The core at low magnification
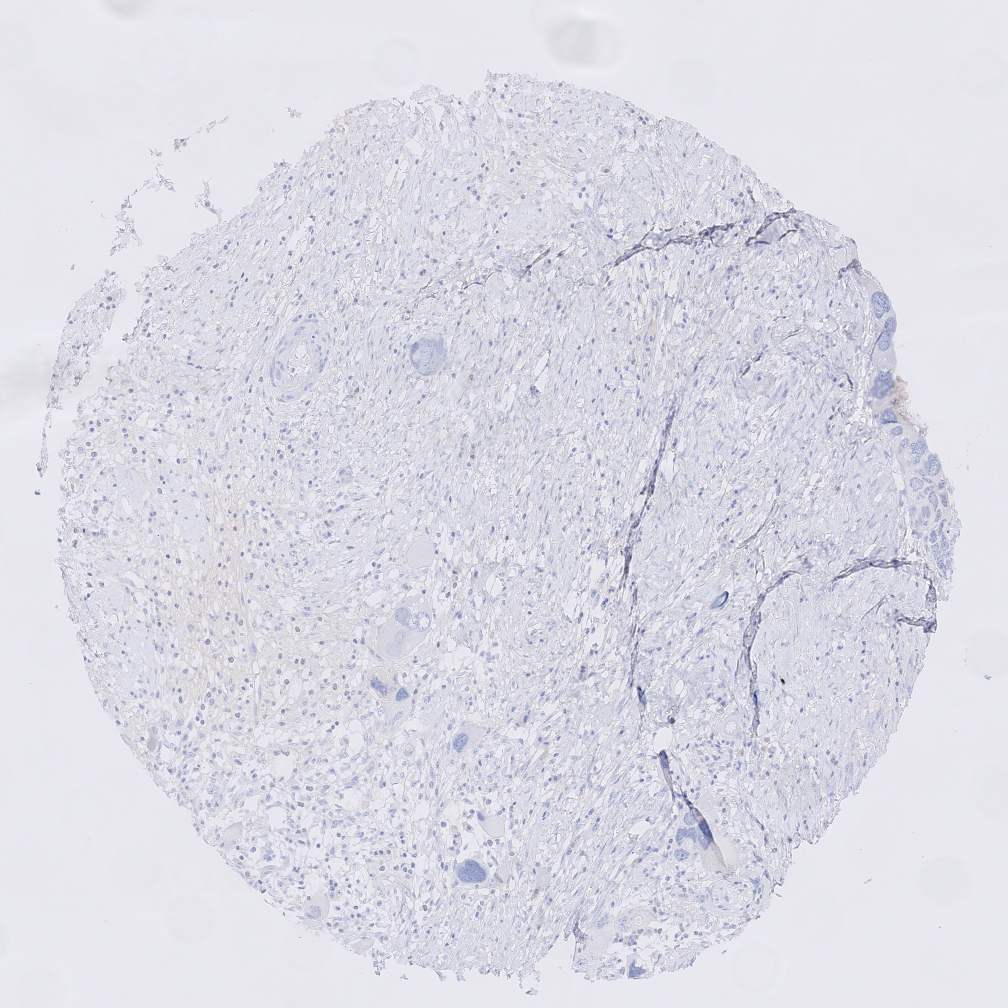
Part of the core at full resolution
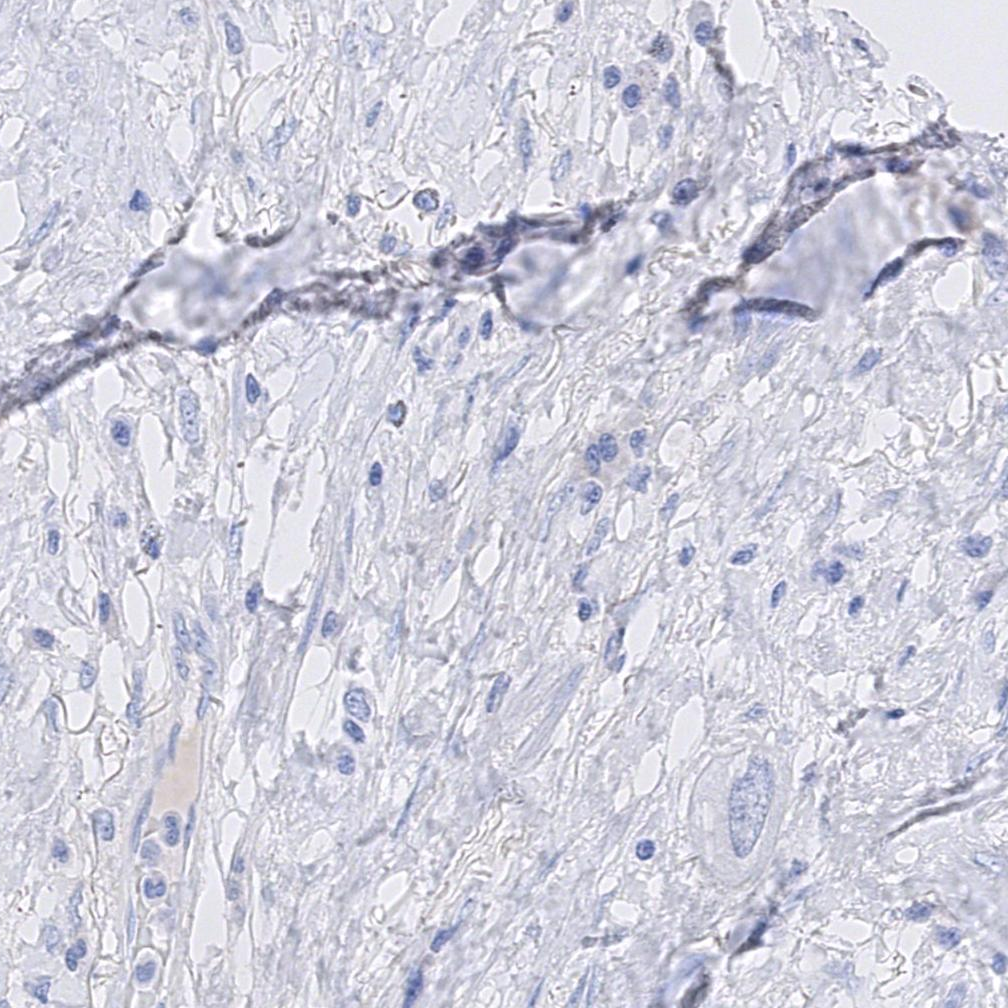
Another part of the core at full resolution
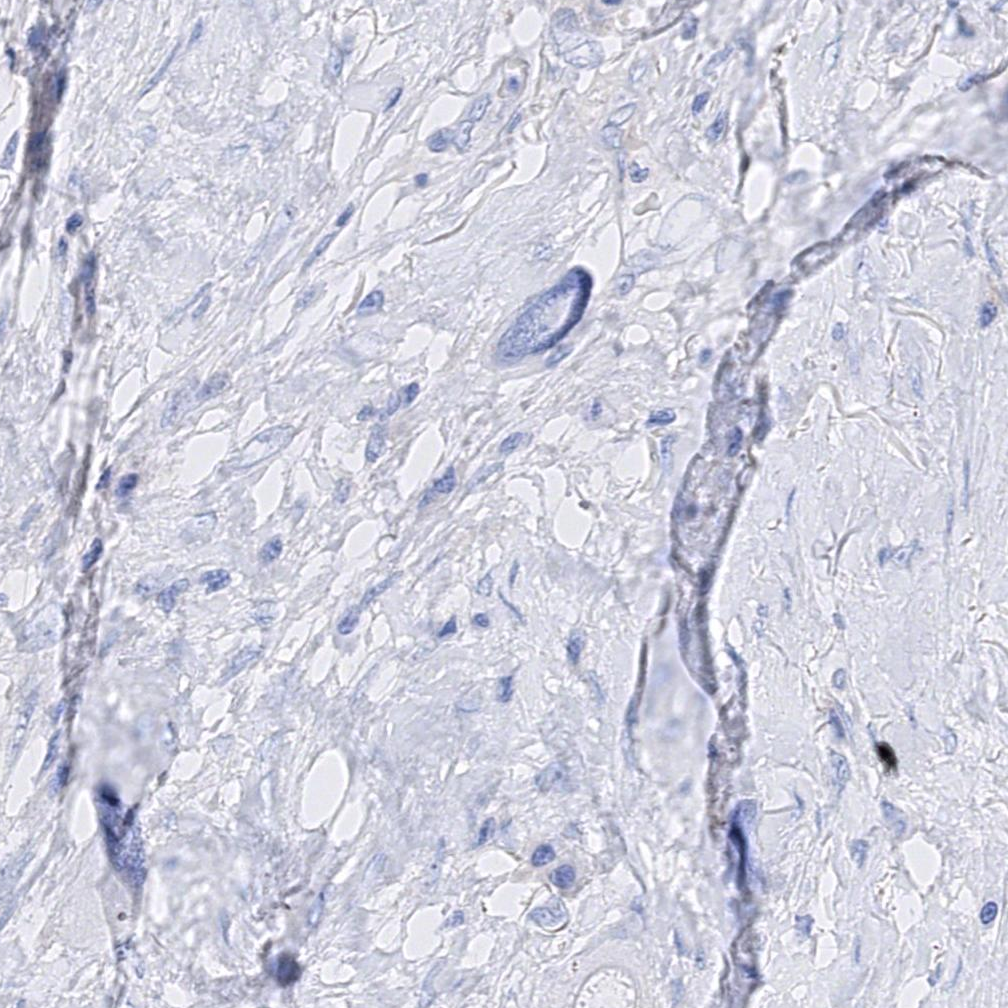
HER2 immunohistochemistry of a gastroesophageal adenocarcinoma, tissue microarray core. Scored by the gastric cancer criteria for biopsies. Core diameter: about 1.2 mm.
HER2 status: negative